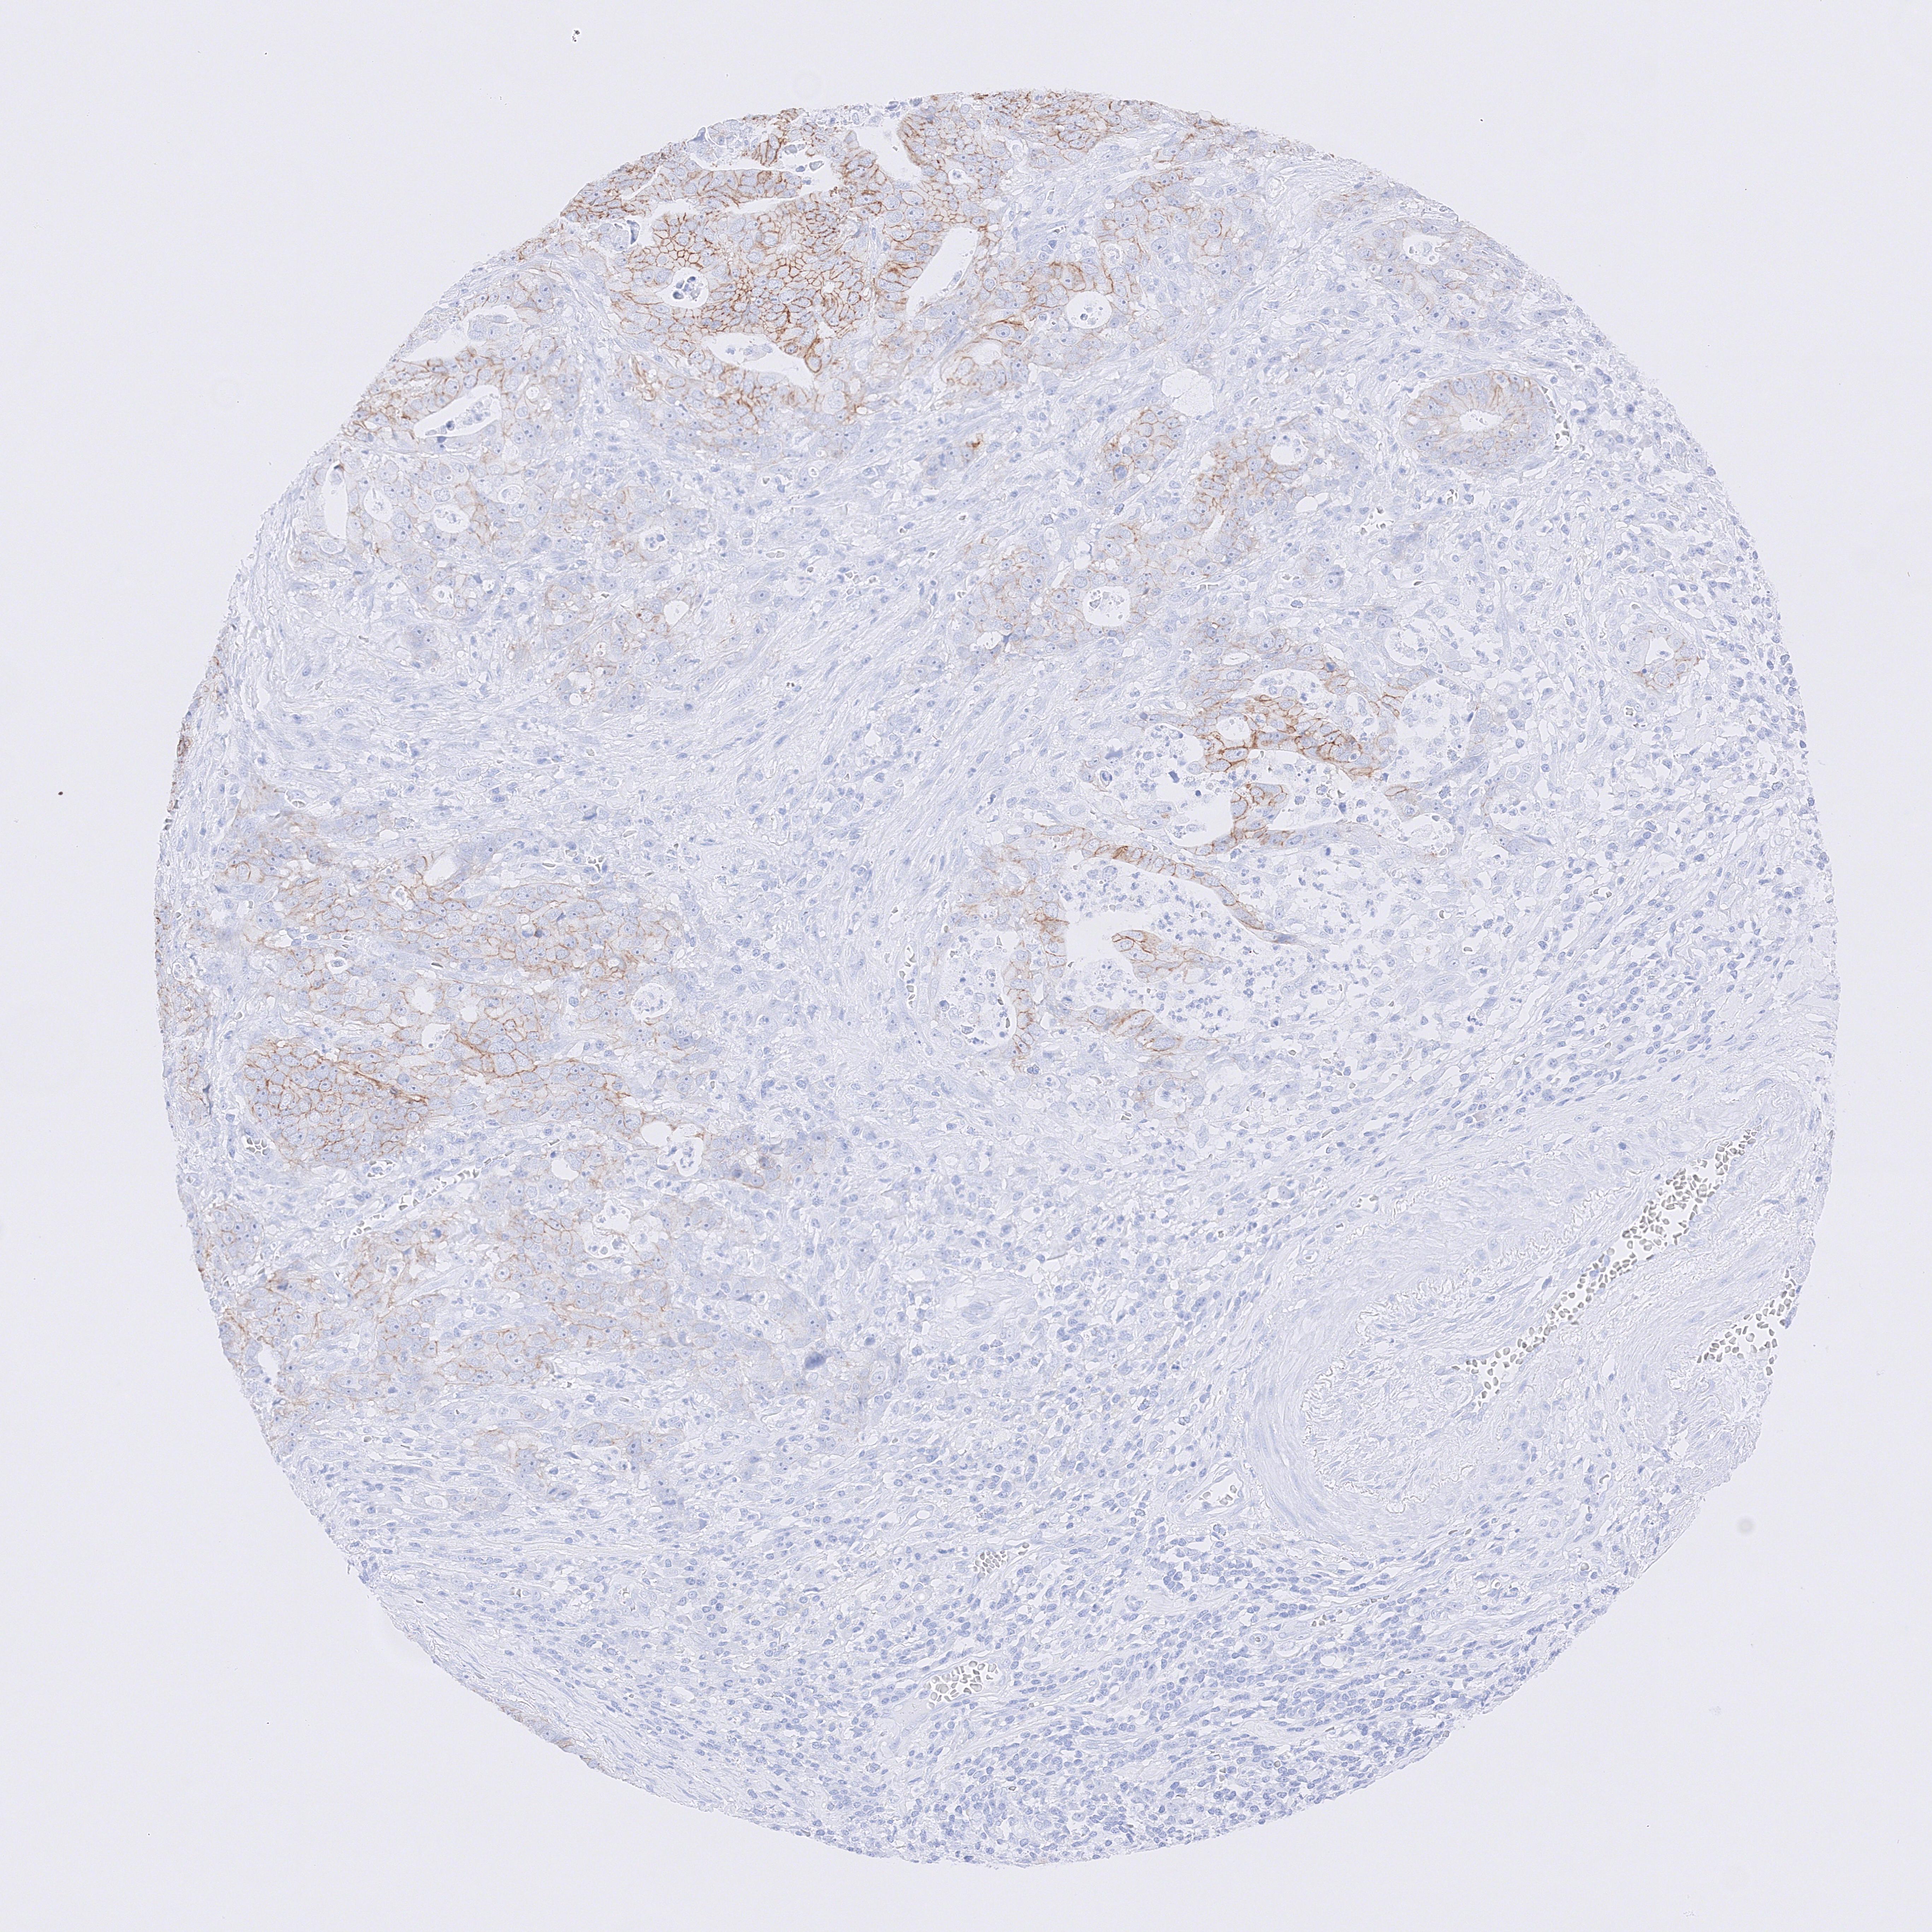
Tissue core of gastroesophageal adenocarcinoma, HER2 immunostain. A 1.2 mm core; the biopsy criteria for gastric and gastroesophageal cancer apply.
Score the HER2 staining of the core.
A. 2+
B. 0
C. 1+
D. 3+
D. 3+